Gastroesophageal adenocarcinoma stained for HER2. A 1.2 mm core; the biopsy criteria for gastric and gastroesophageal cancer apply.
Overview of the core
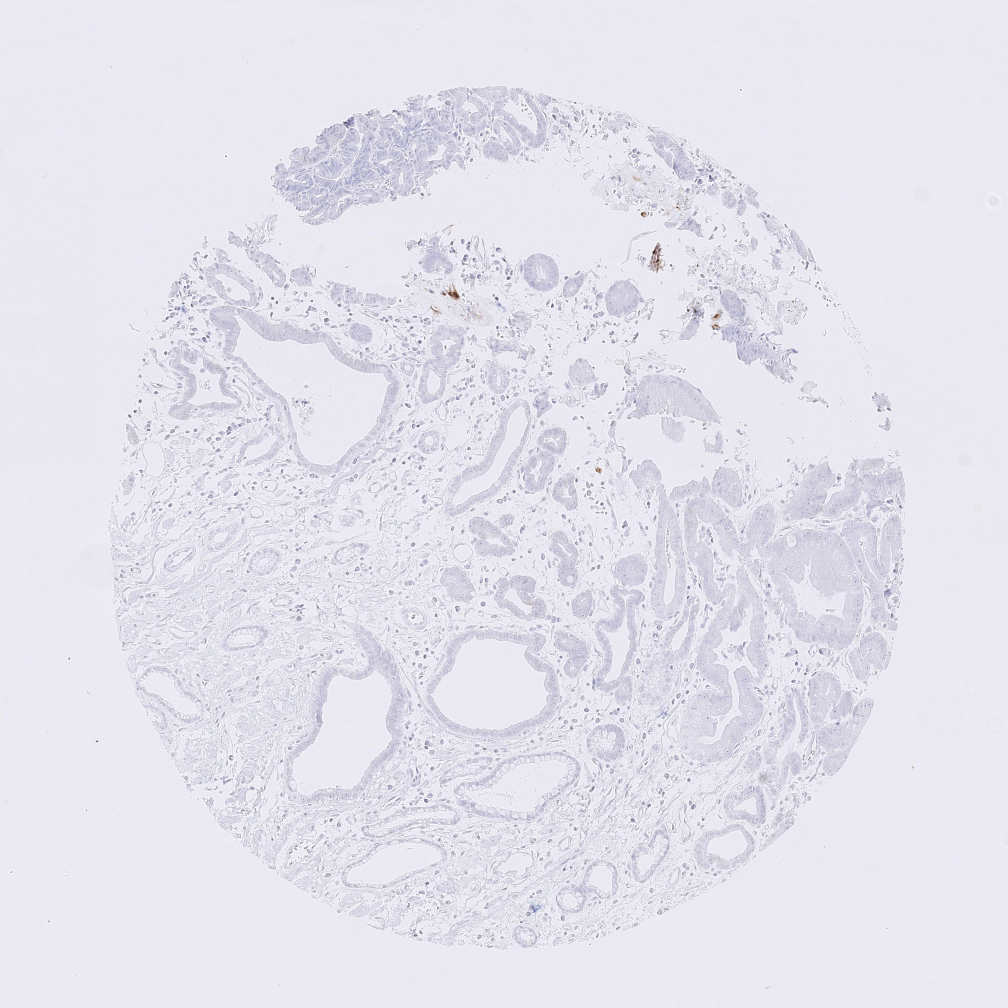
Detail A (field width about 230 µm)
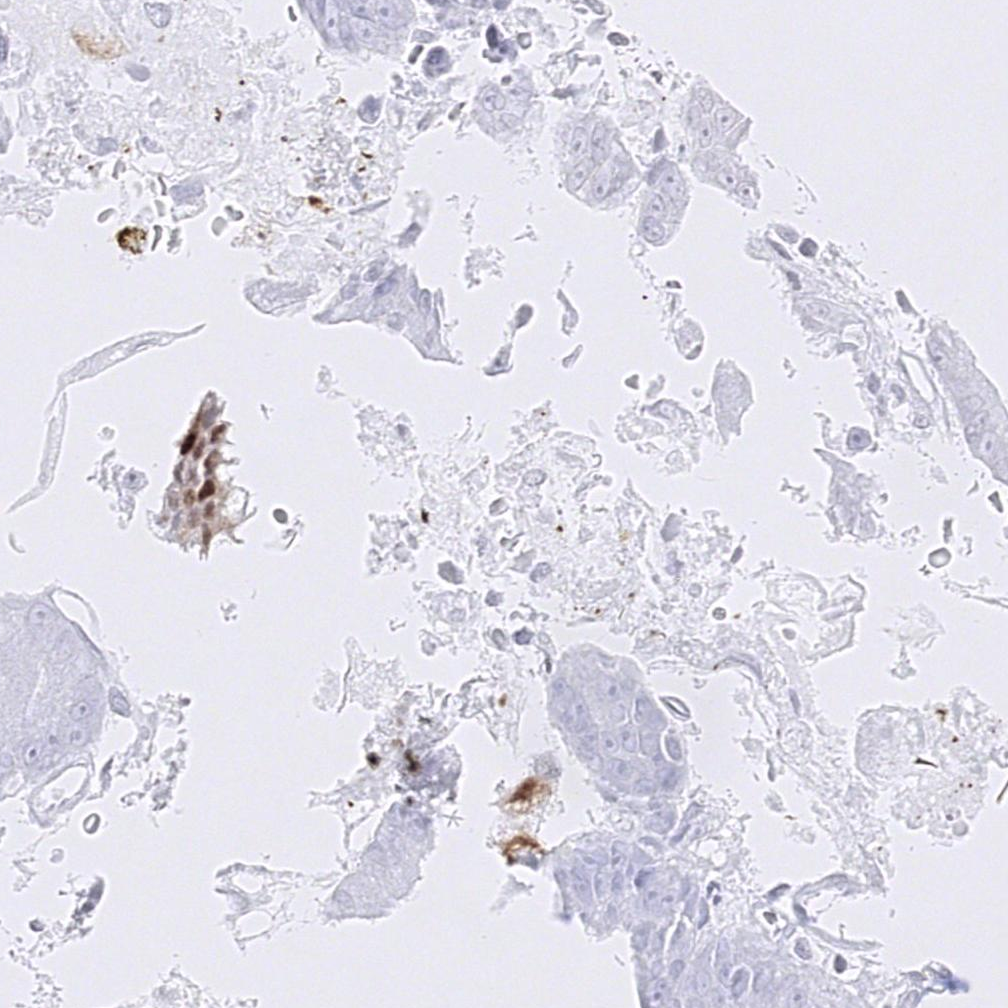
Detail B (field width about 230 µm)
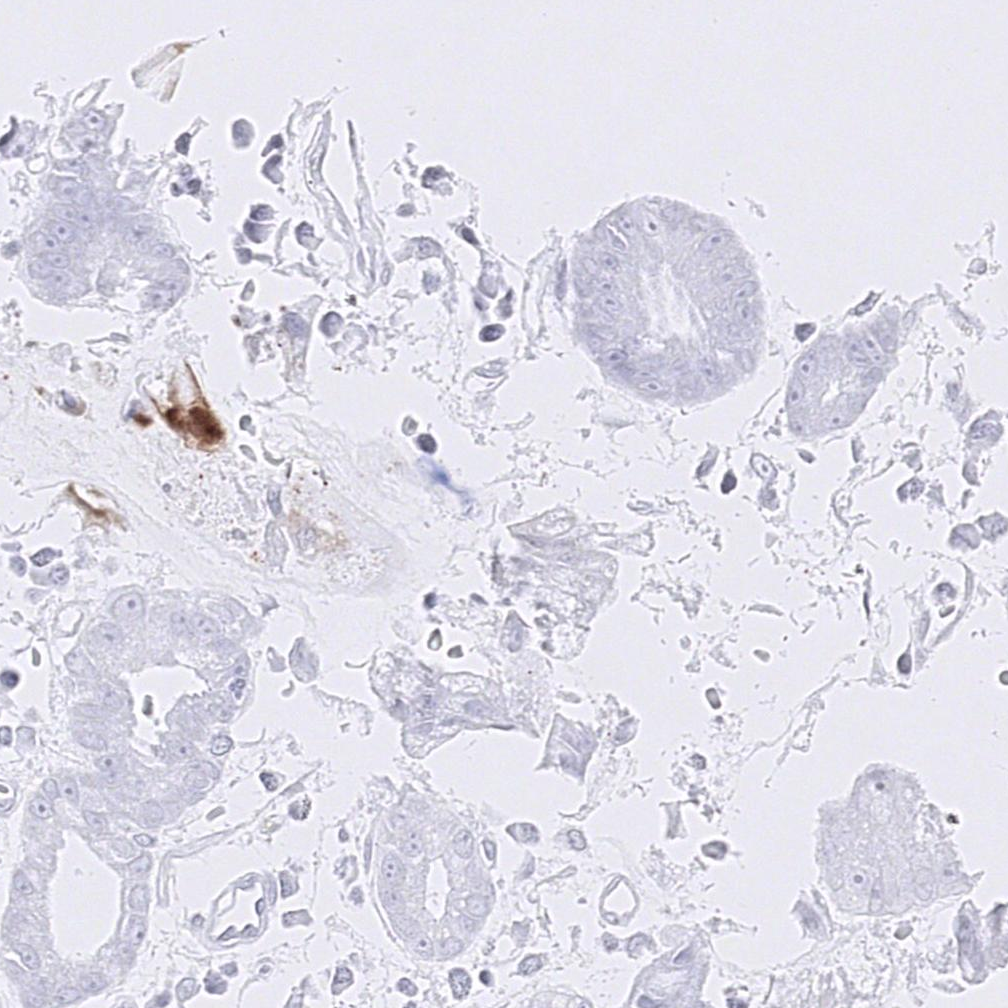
IHC score: 0, negative. This score means no group of 5 or more tumor cells with membrane staining.